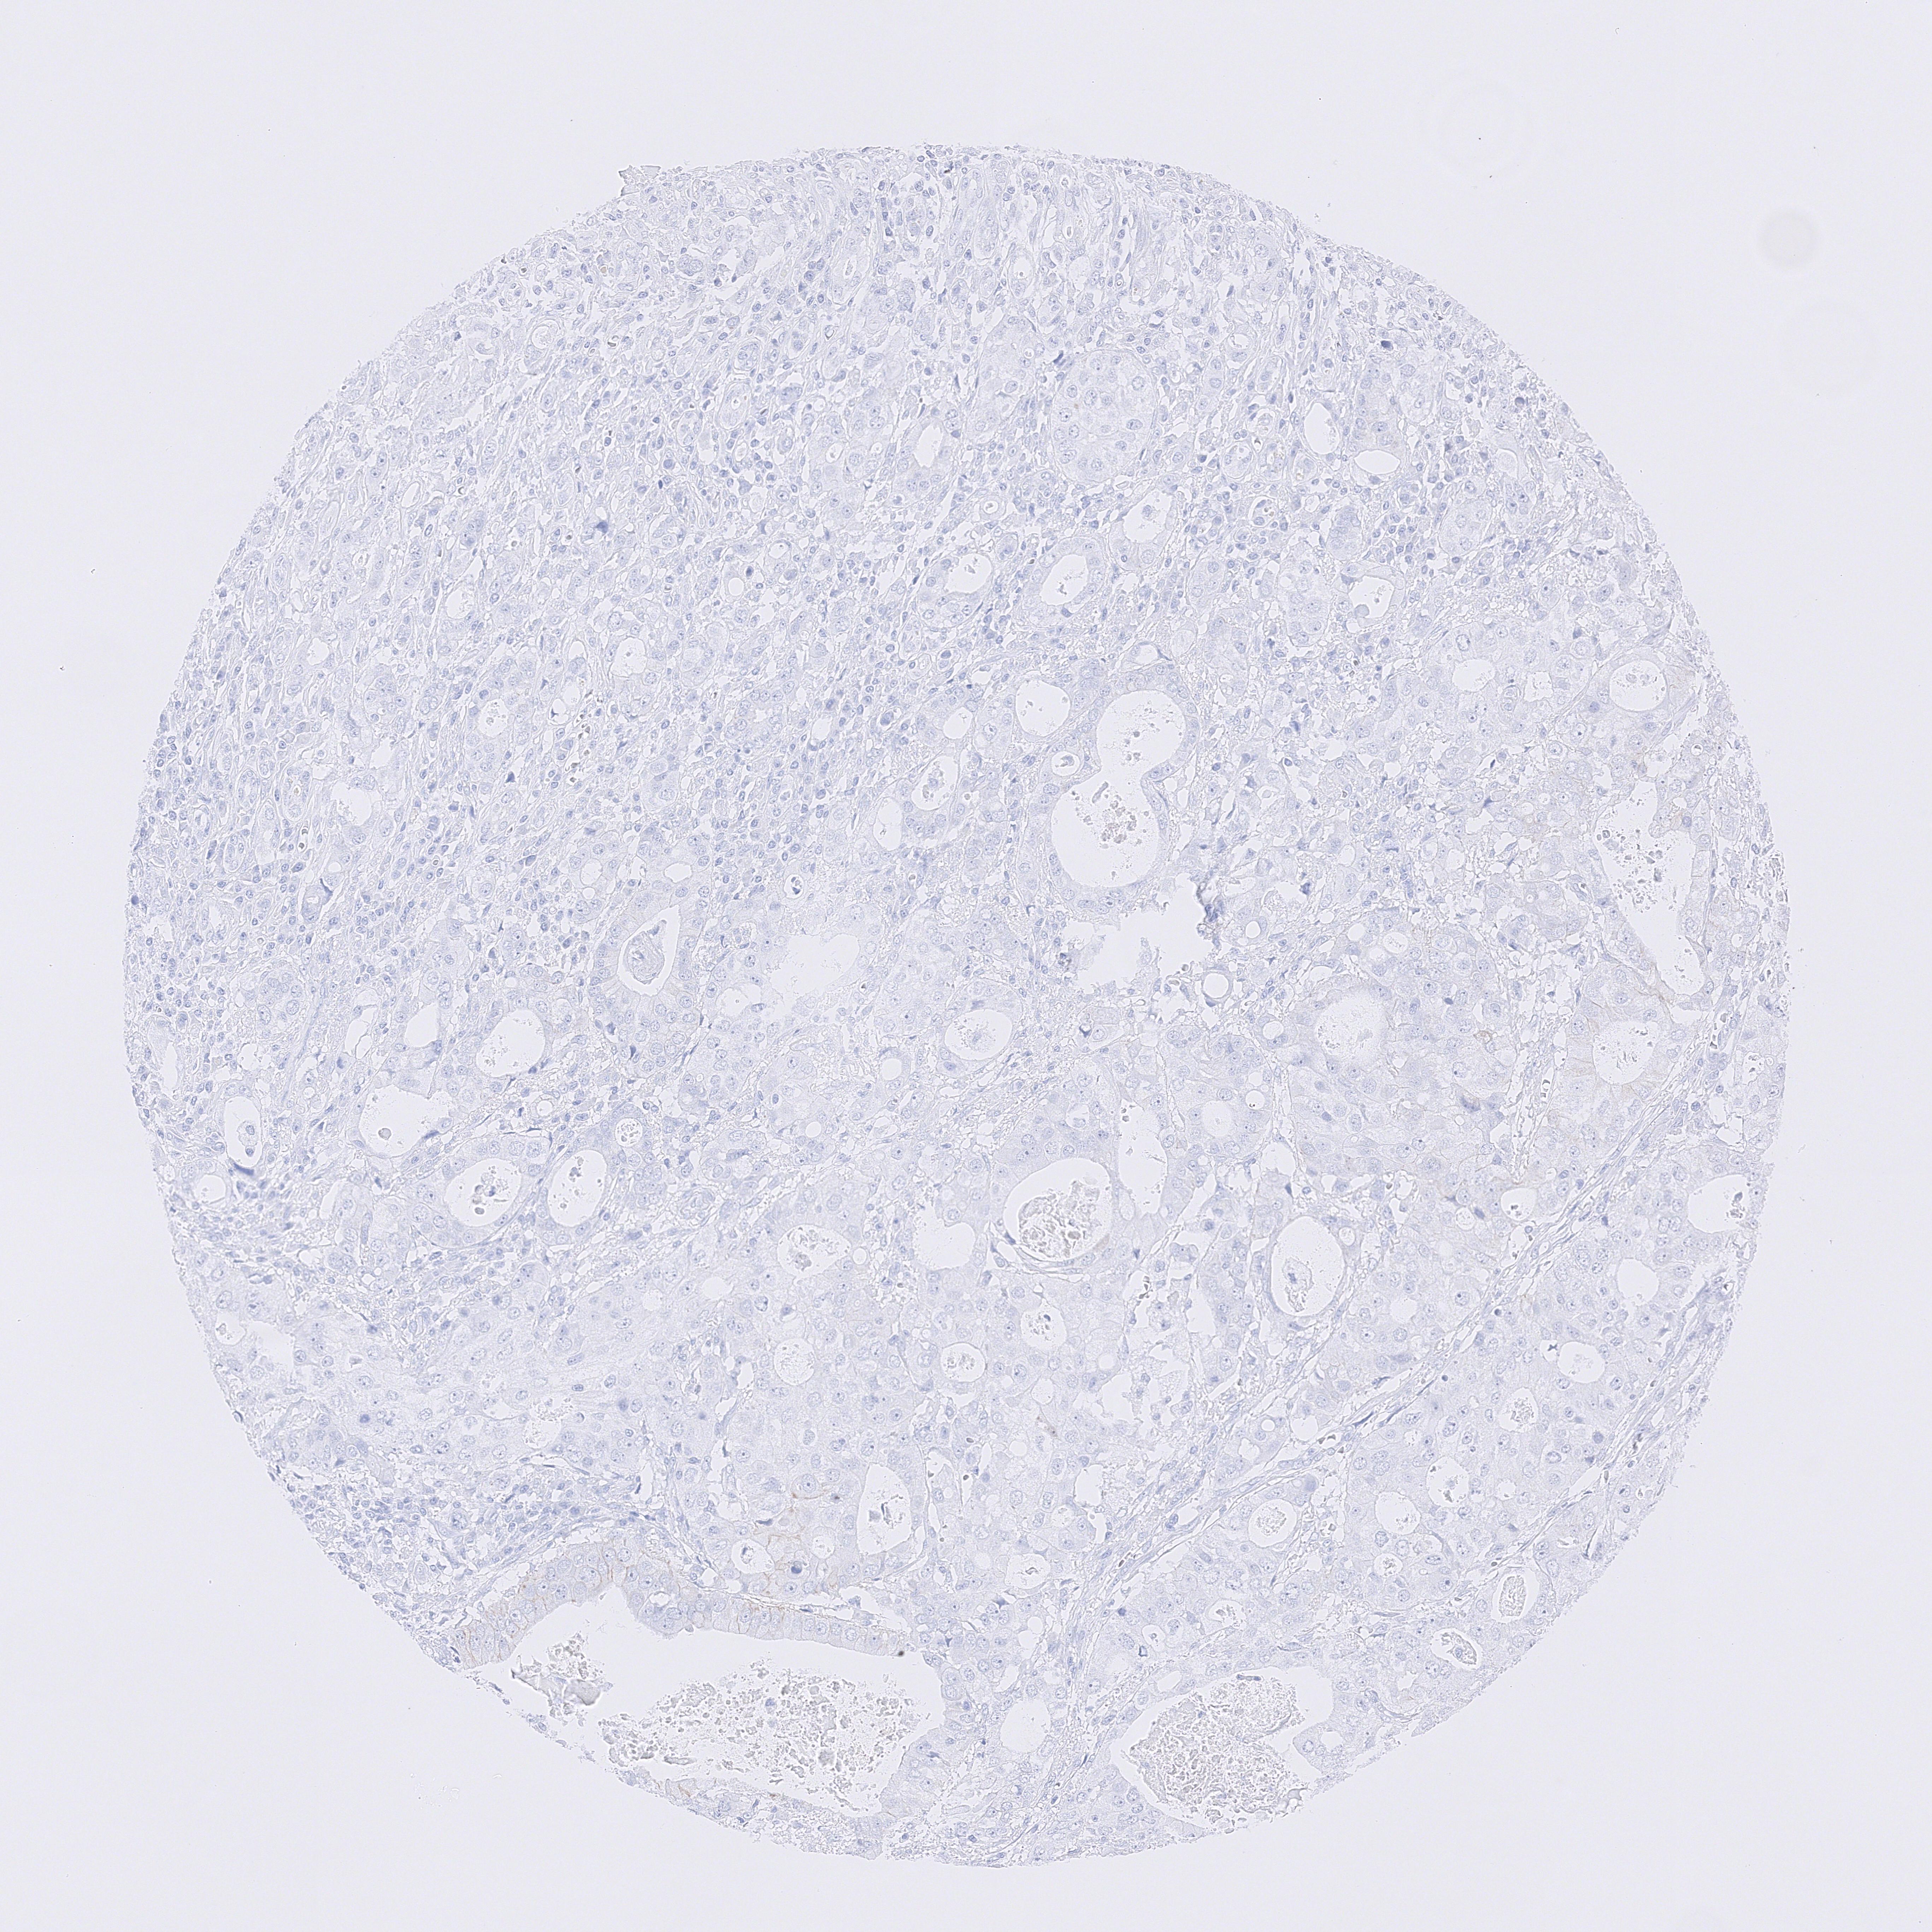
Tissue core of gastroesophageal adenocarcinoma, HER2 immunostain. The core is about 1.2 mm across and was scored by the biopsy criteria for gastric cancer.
HER2 IHC score: 0 (negative).